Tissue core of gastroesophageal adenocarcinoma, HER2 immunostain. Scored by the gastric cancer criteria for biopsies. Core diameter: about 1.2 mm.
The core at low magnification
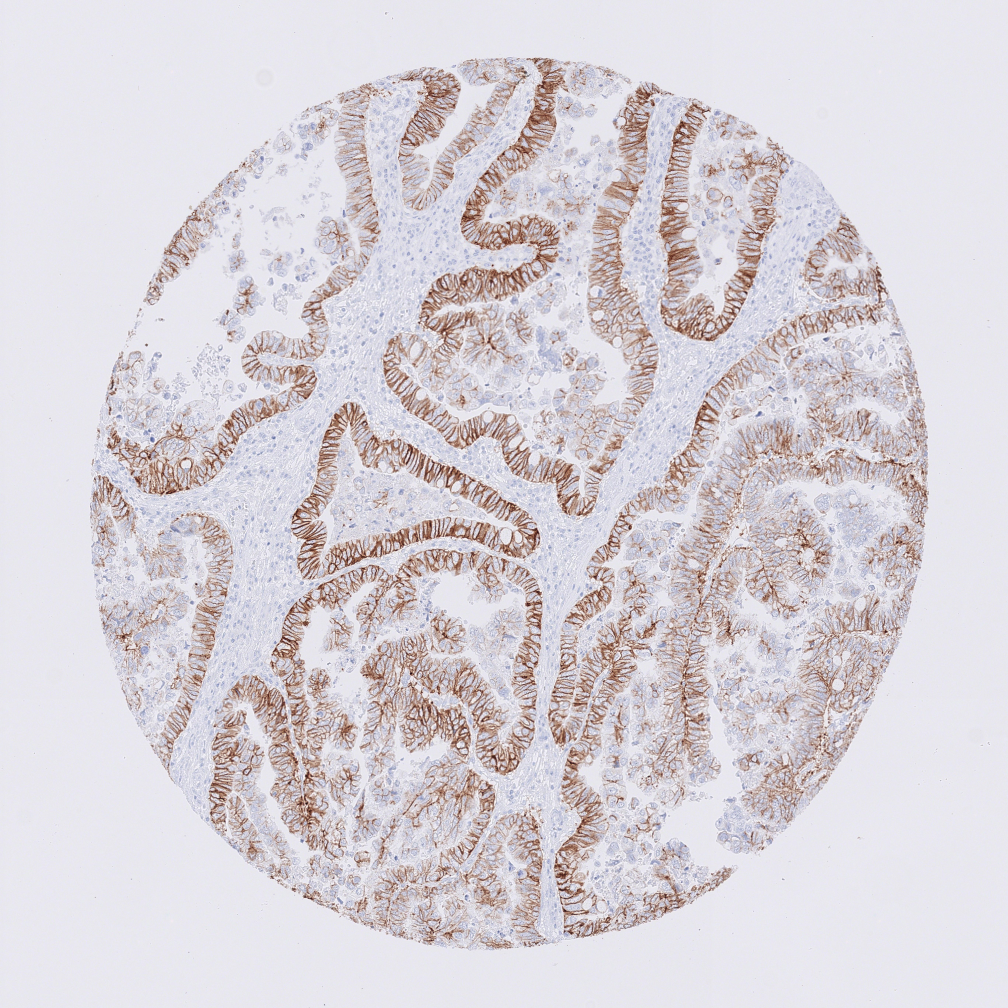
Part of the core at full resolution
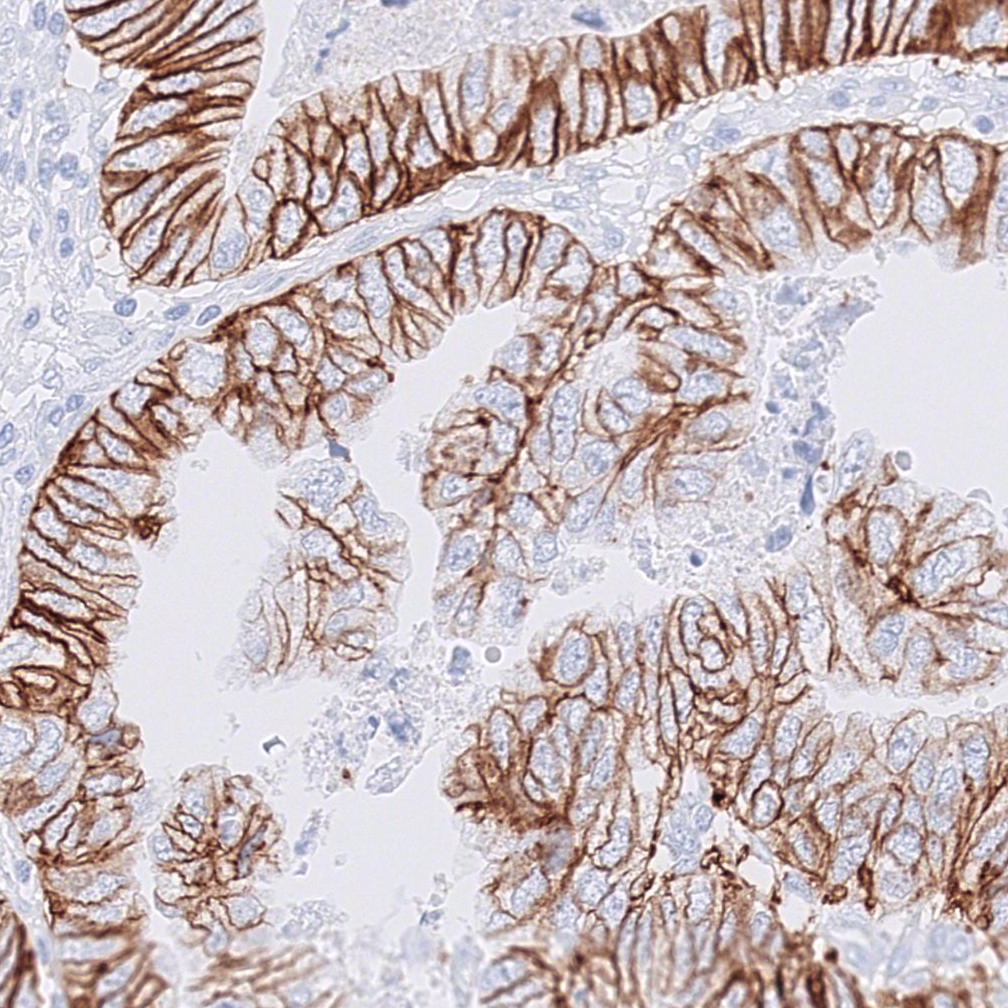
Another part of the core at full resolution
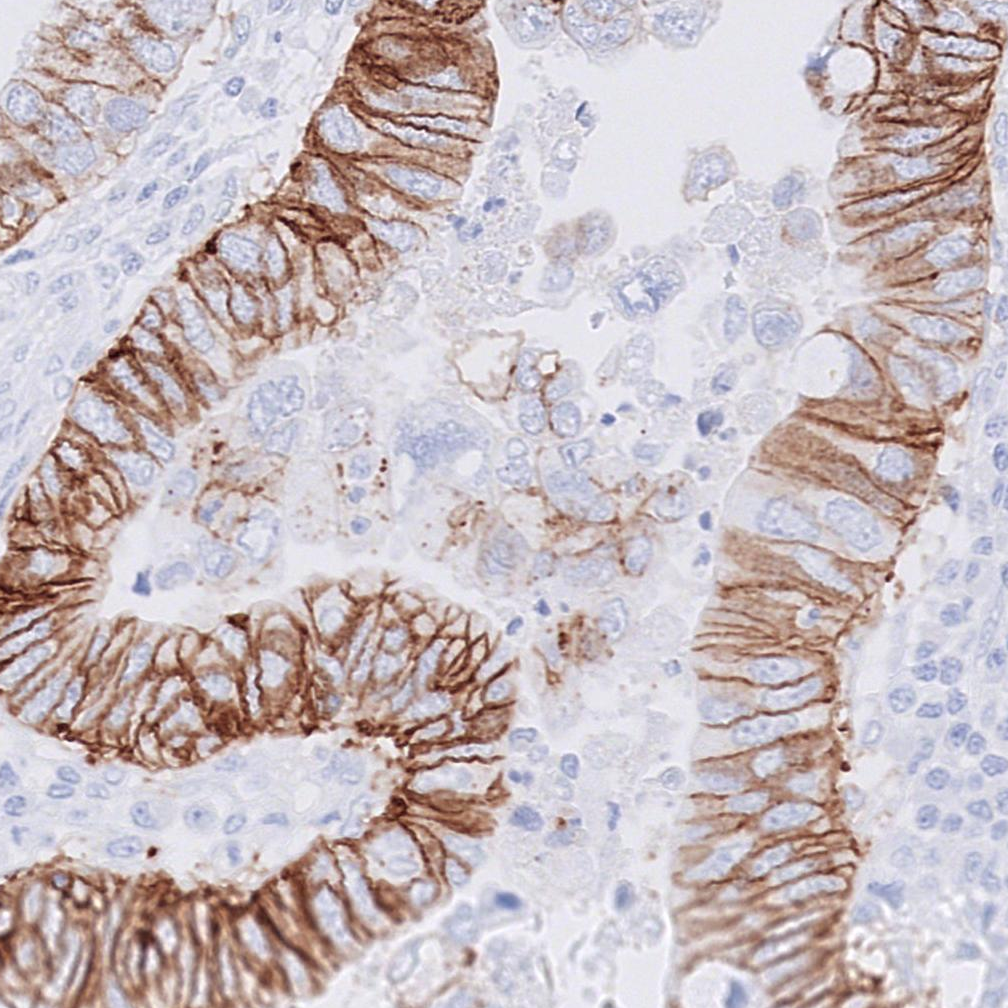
HER2 IHC score: 3+ (positive).